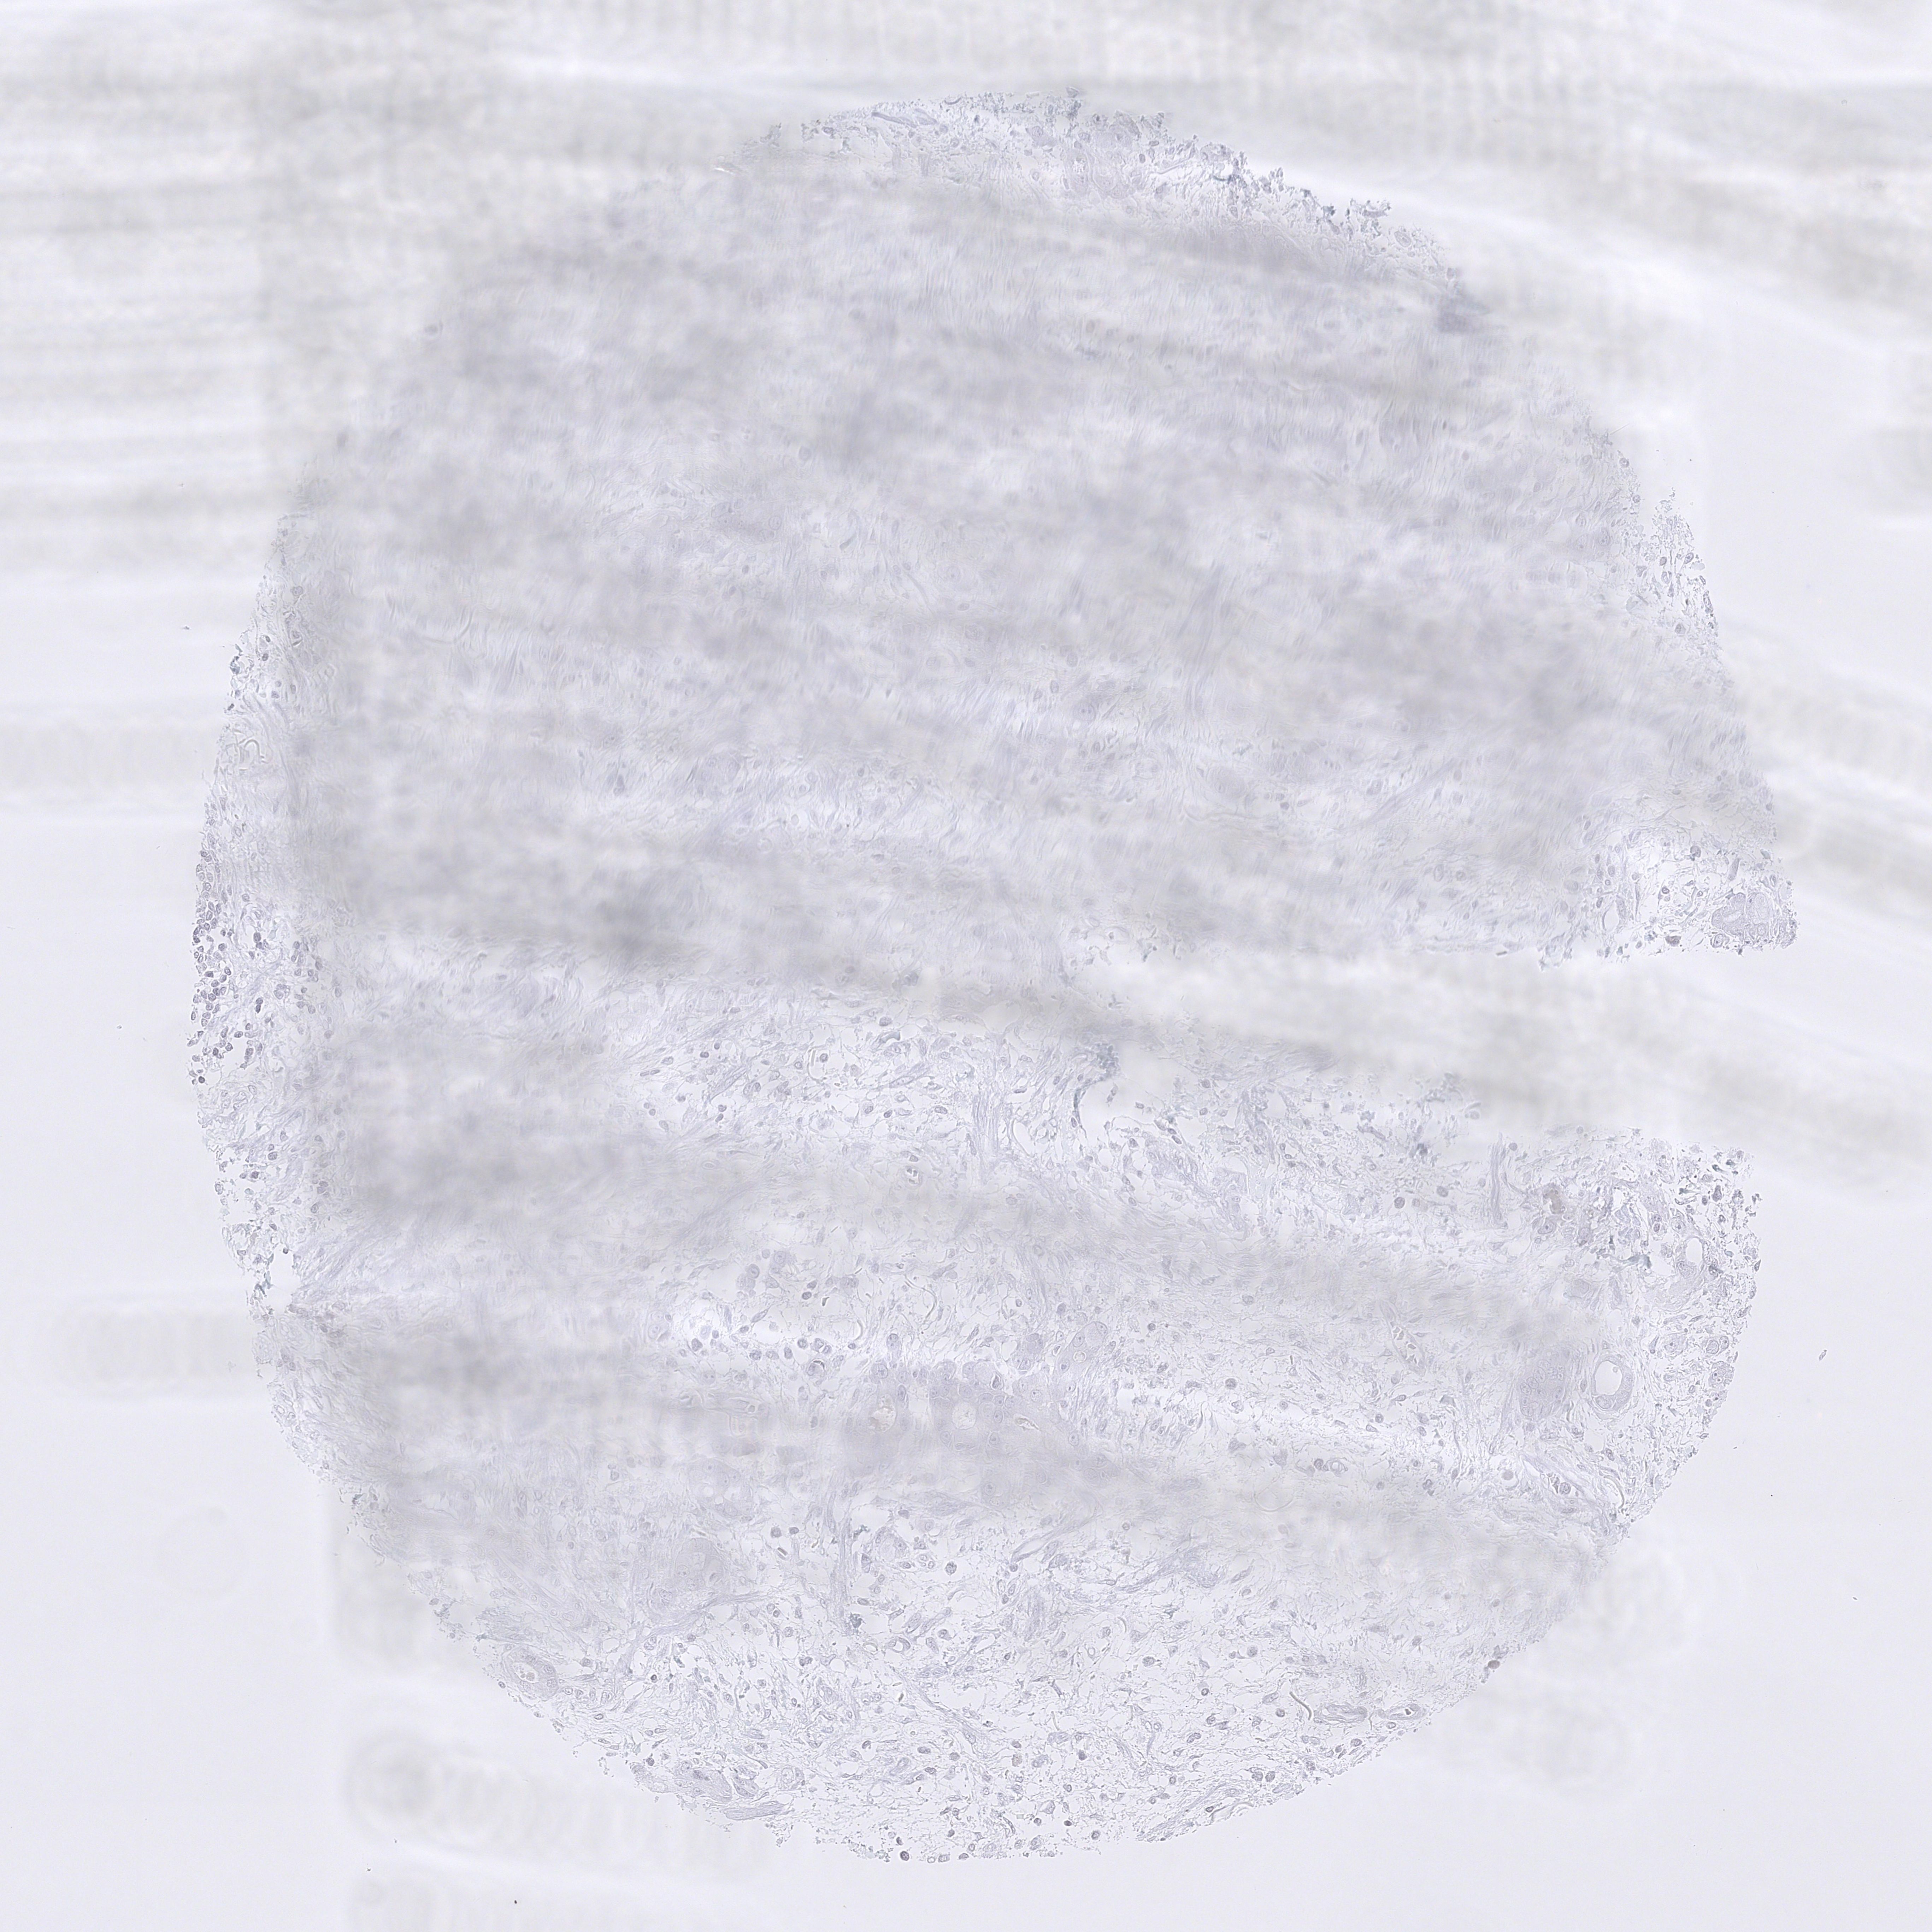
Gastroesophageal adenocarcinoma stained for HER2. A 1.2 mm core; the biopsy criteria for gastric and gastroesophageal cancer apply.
IHC score: 0
Interpretation: negative